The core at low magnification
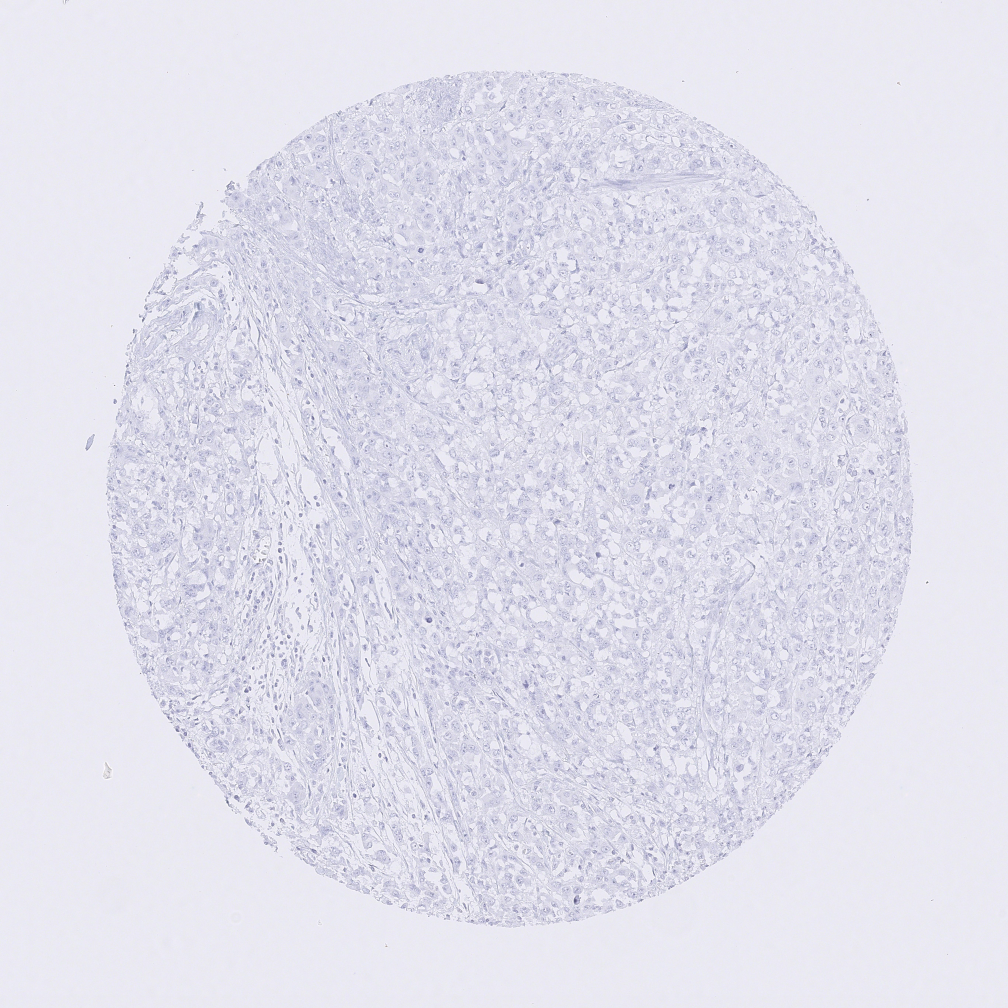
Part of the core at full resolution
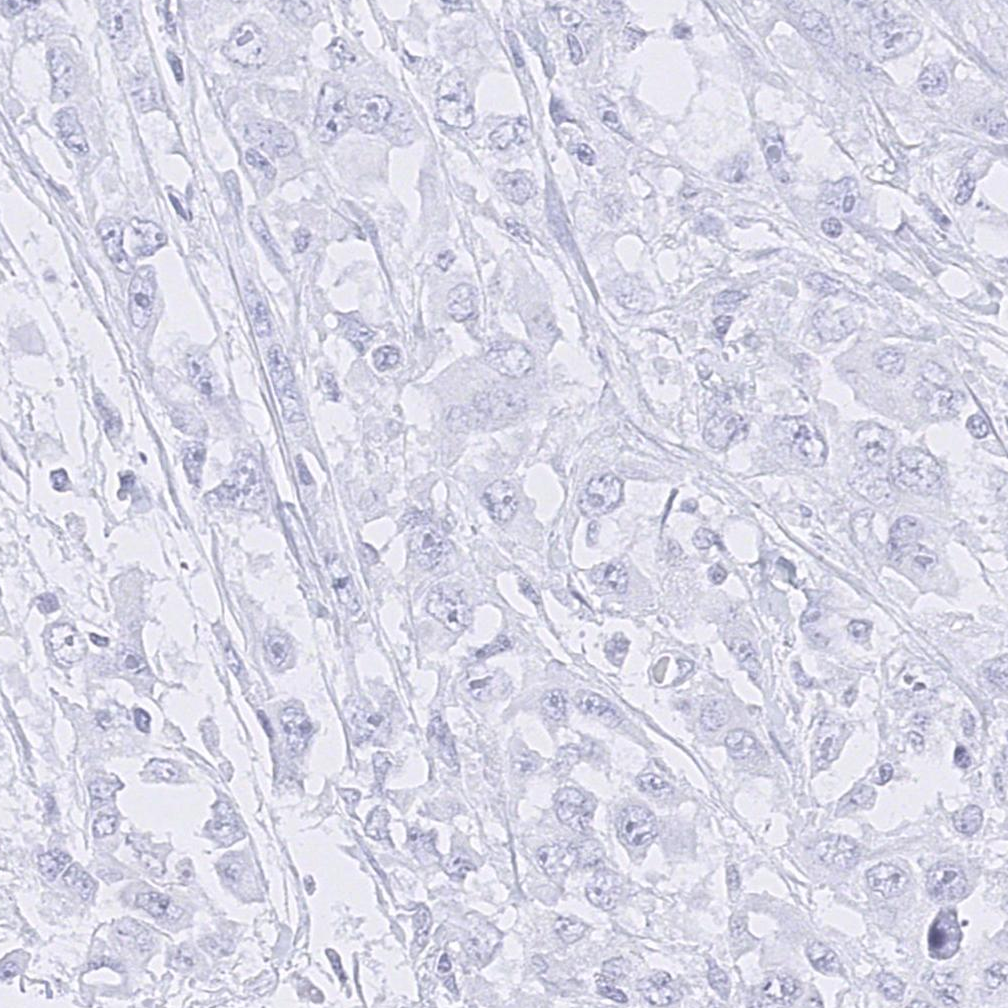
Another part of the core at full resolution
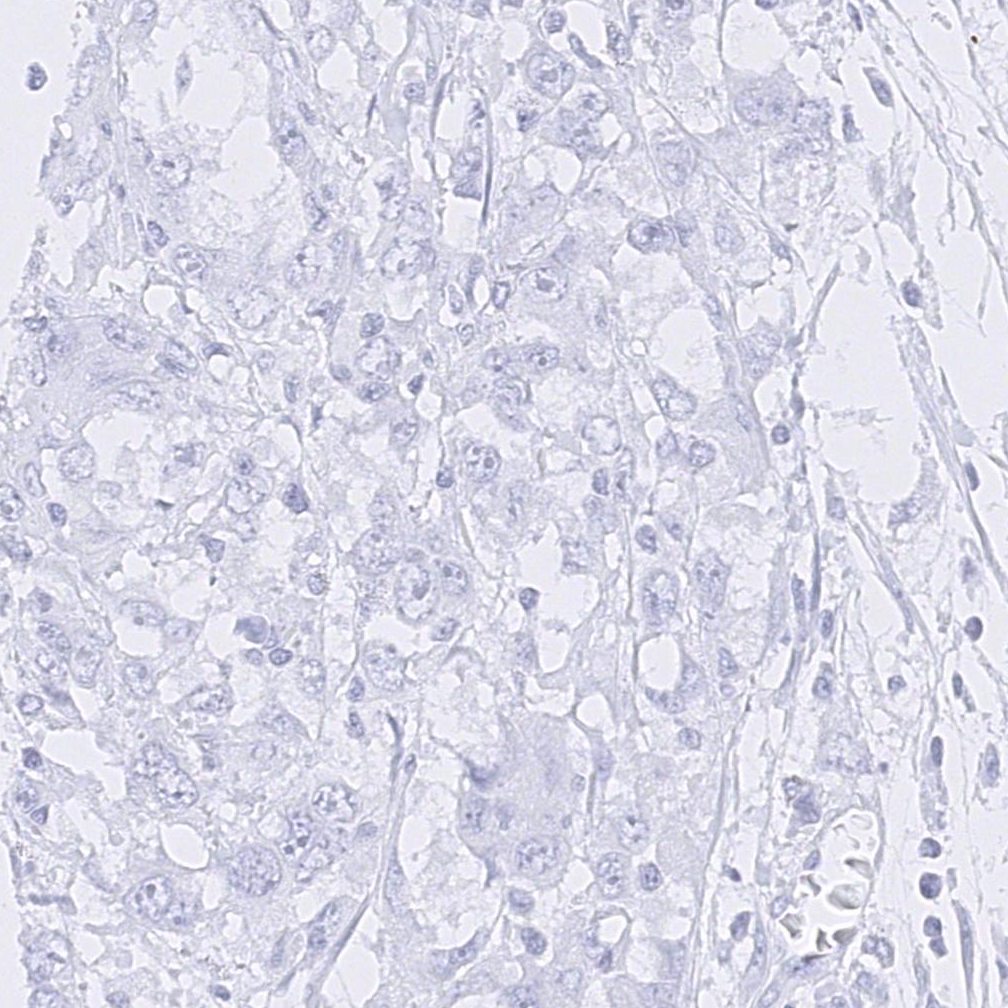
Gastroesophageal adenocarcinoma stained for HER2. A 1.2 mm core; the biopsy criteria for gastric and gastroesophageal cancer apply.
IHC score 0, defined as no membrane staining, or staining in fewer than 5 tumor cells. The result is negative.